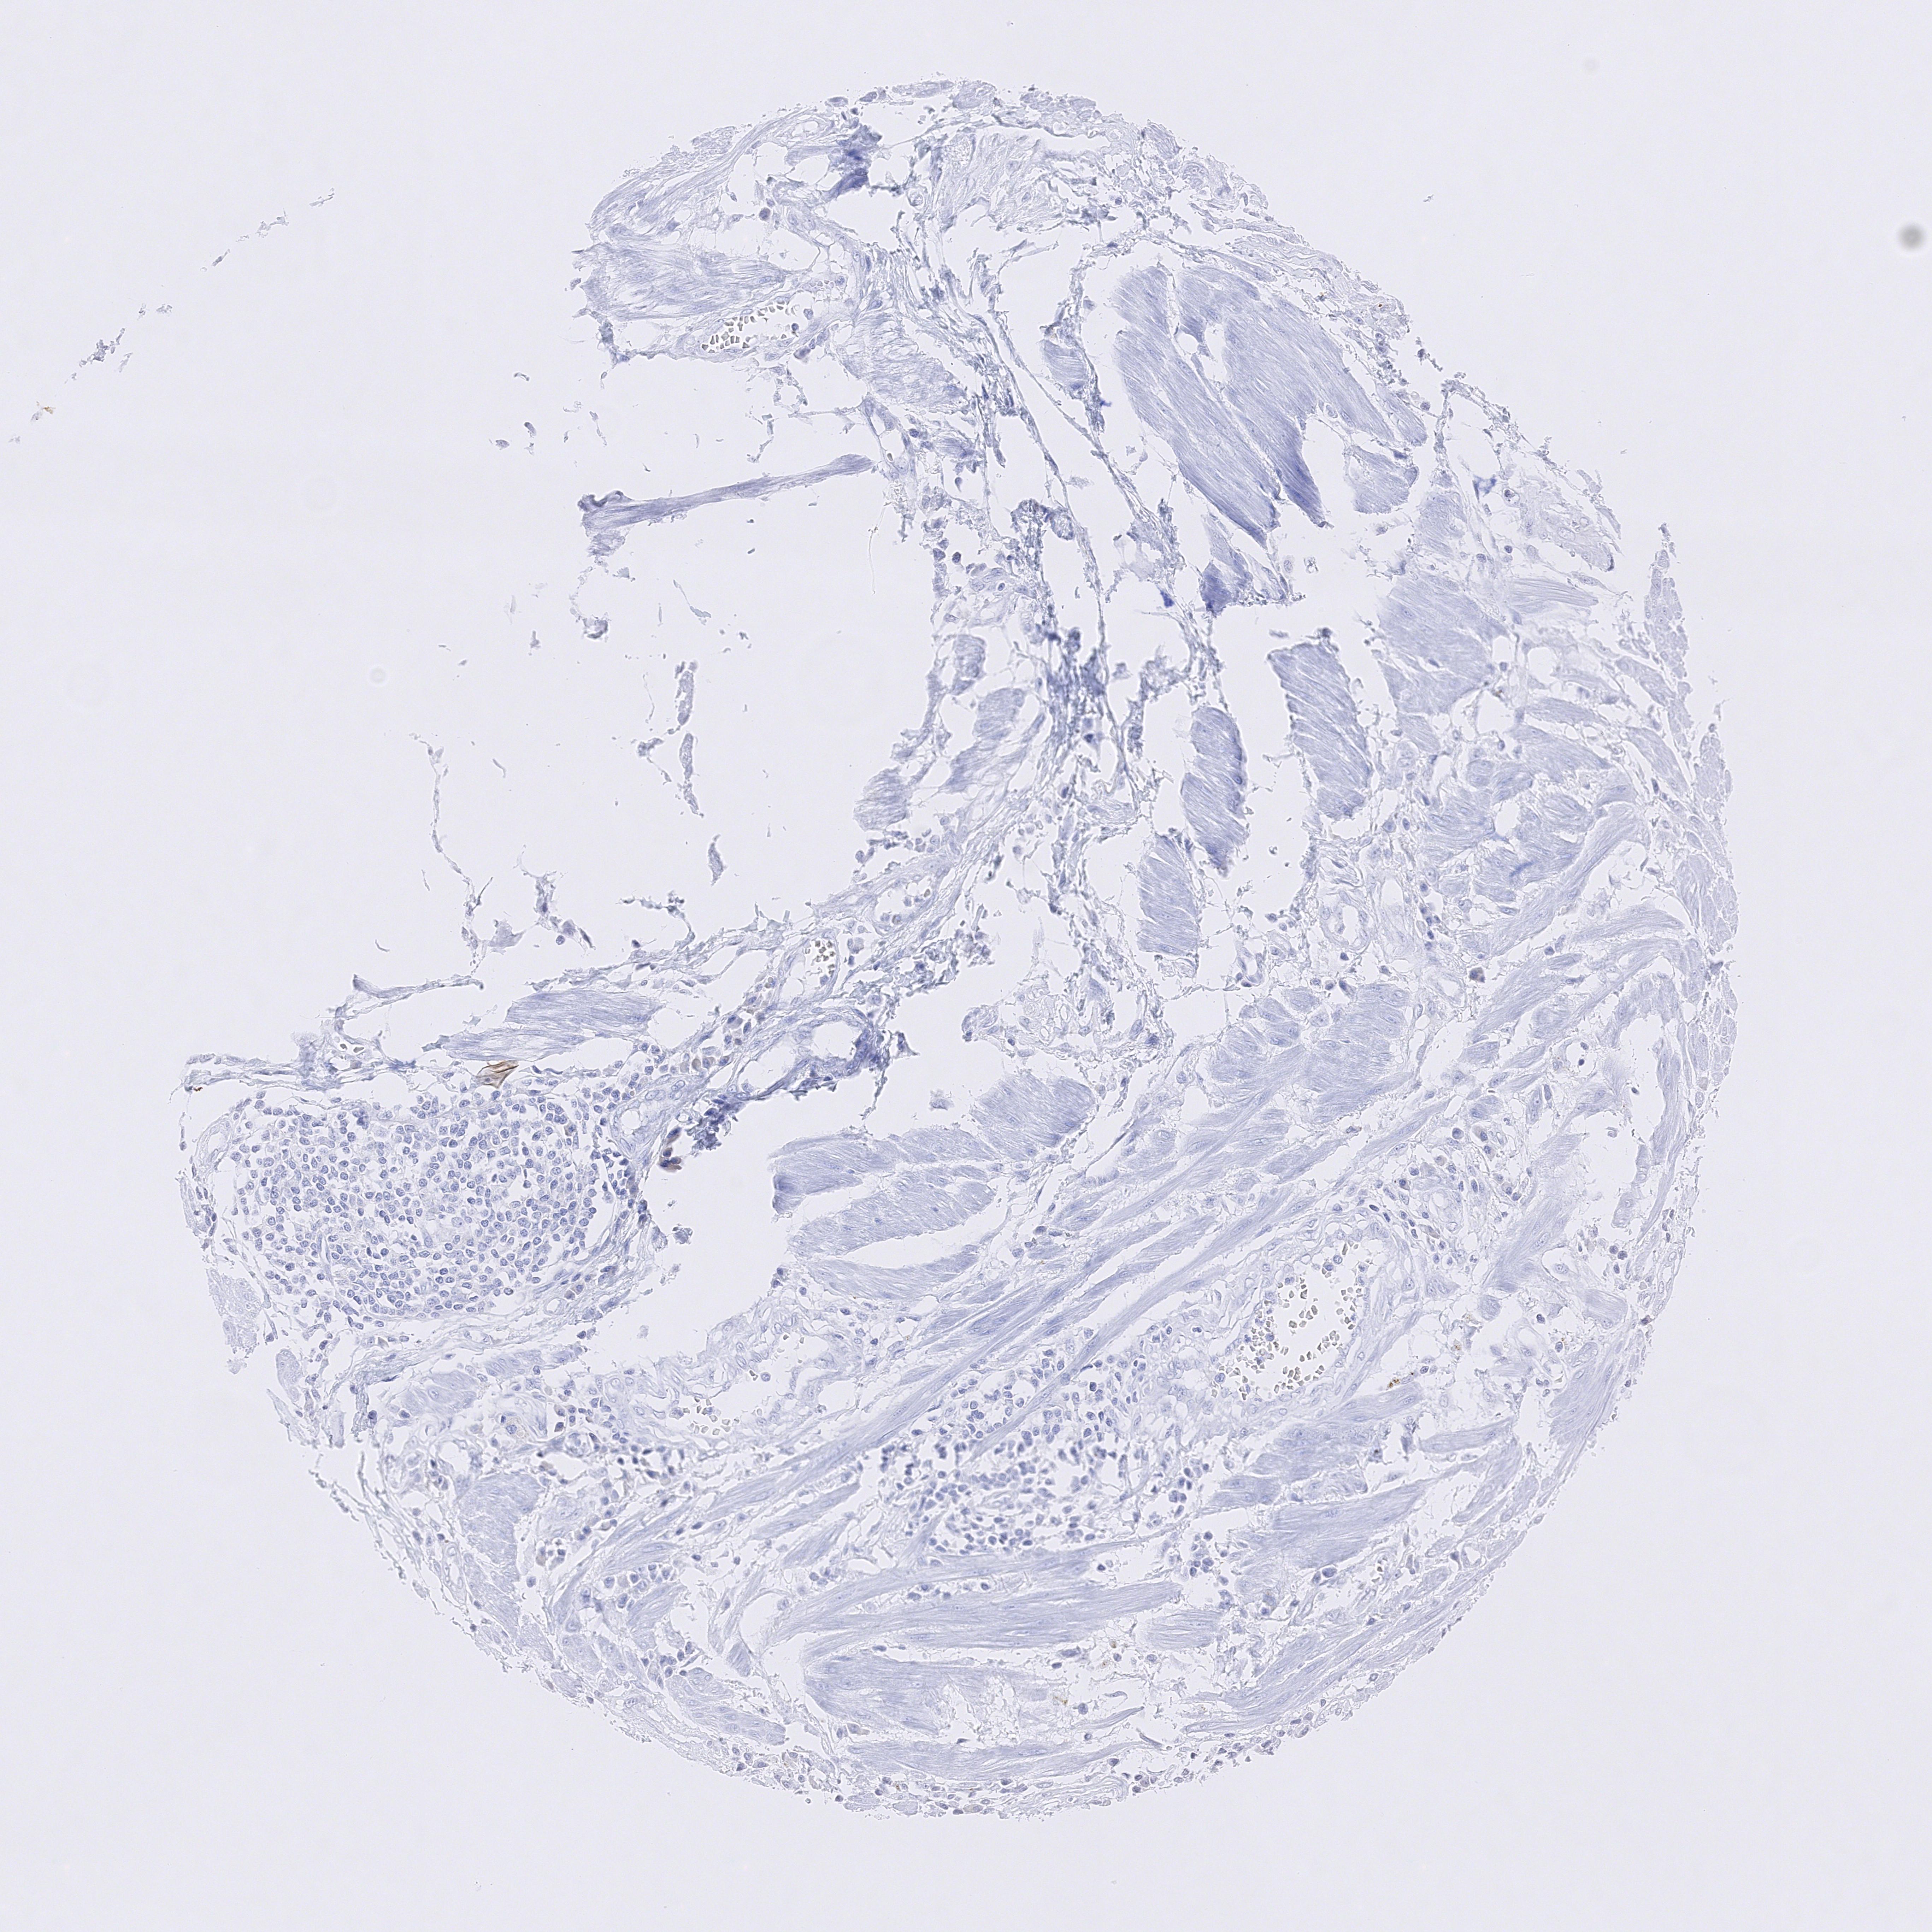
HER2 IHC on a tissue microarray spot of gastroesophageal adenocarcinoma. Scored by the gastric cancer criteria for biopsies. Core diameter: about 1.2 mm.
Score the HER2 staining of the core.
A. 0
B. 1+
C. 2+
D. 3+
A. 0